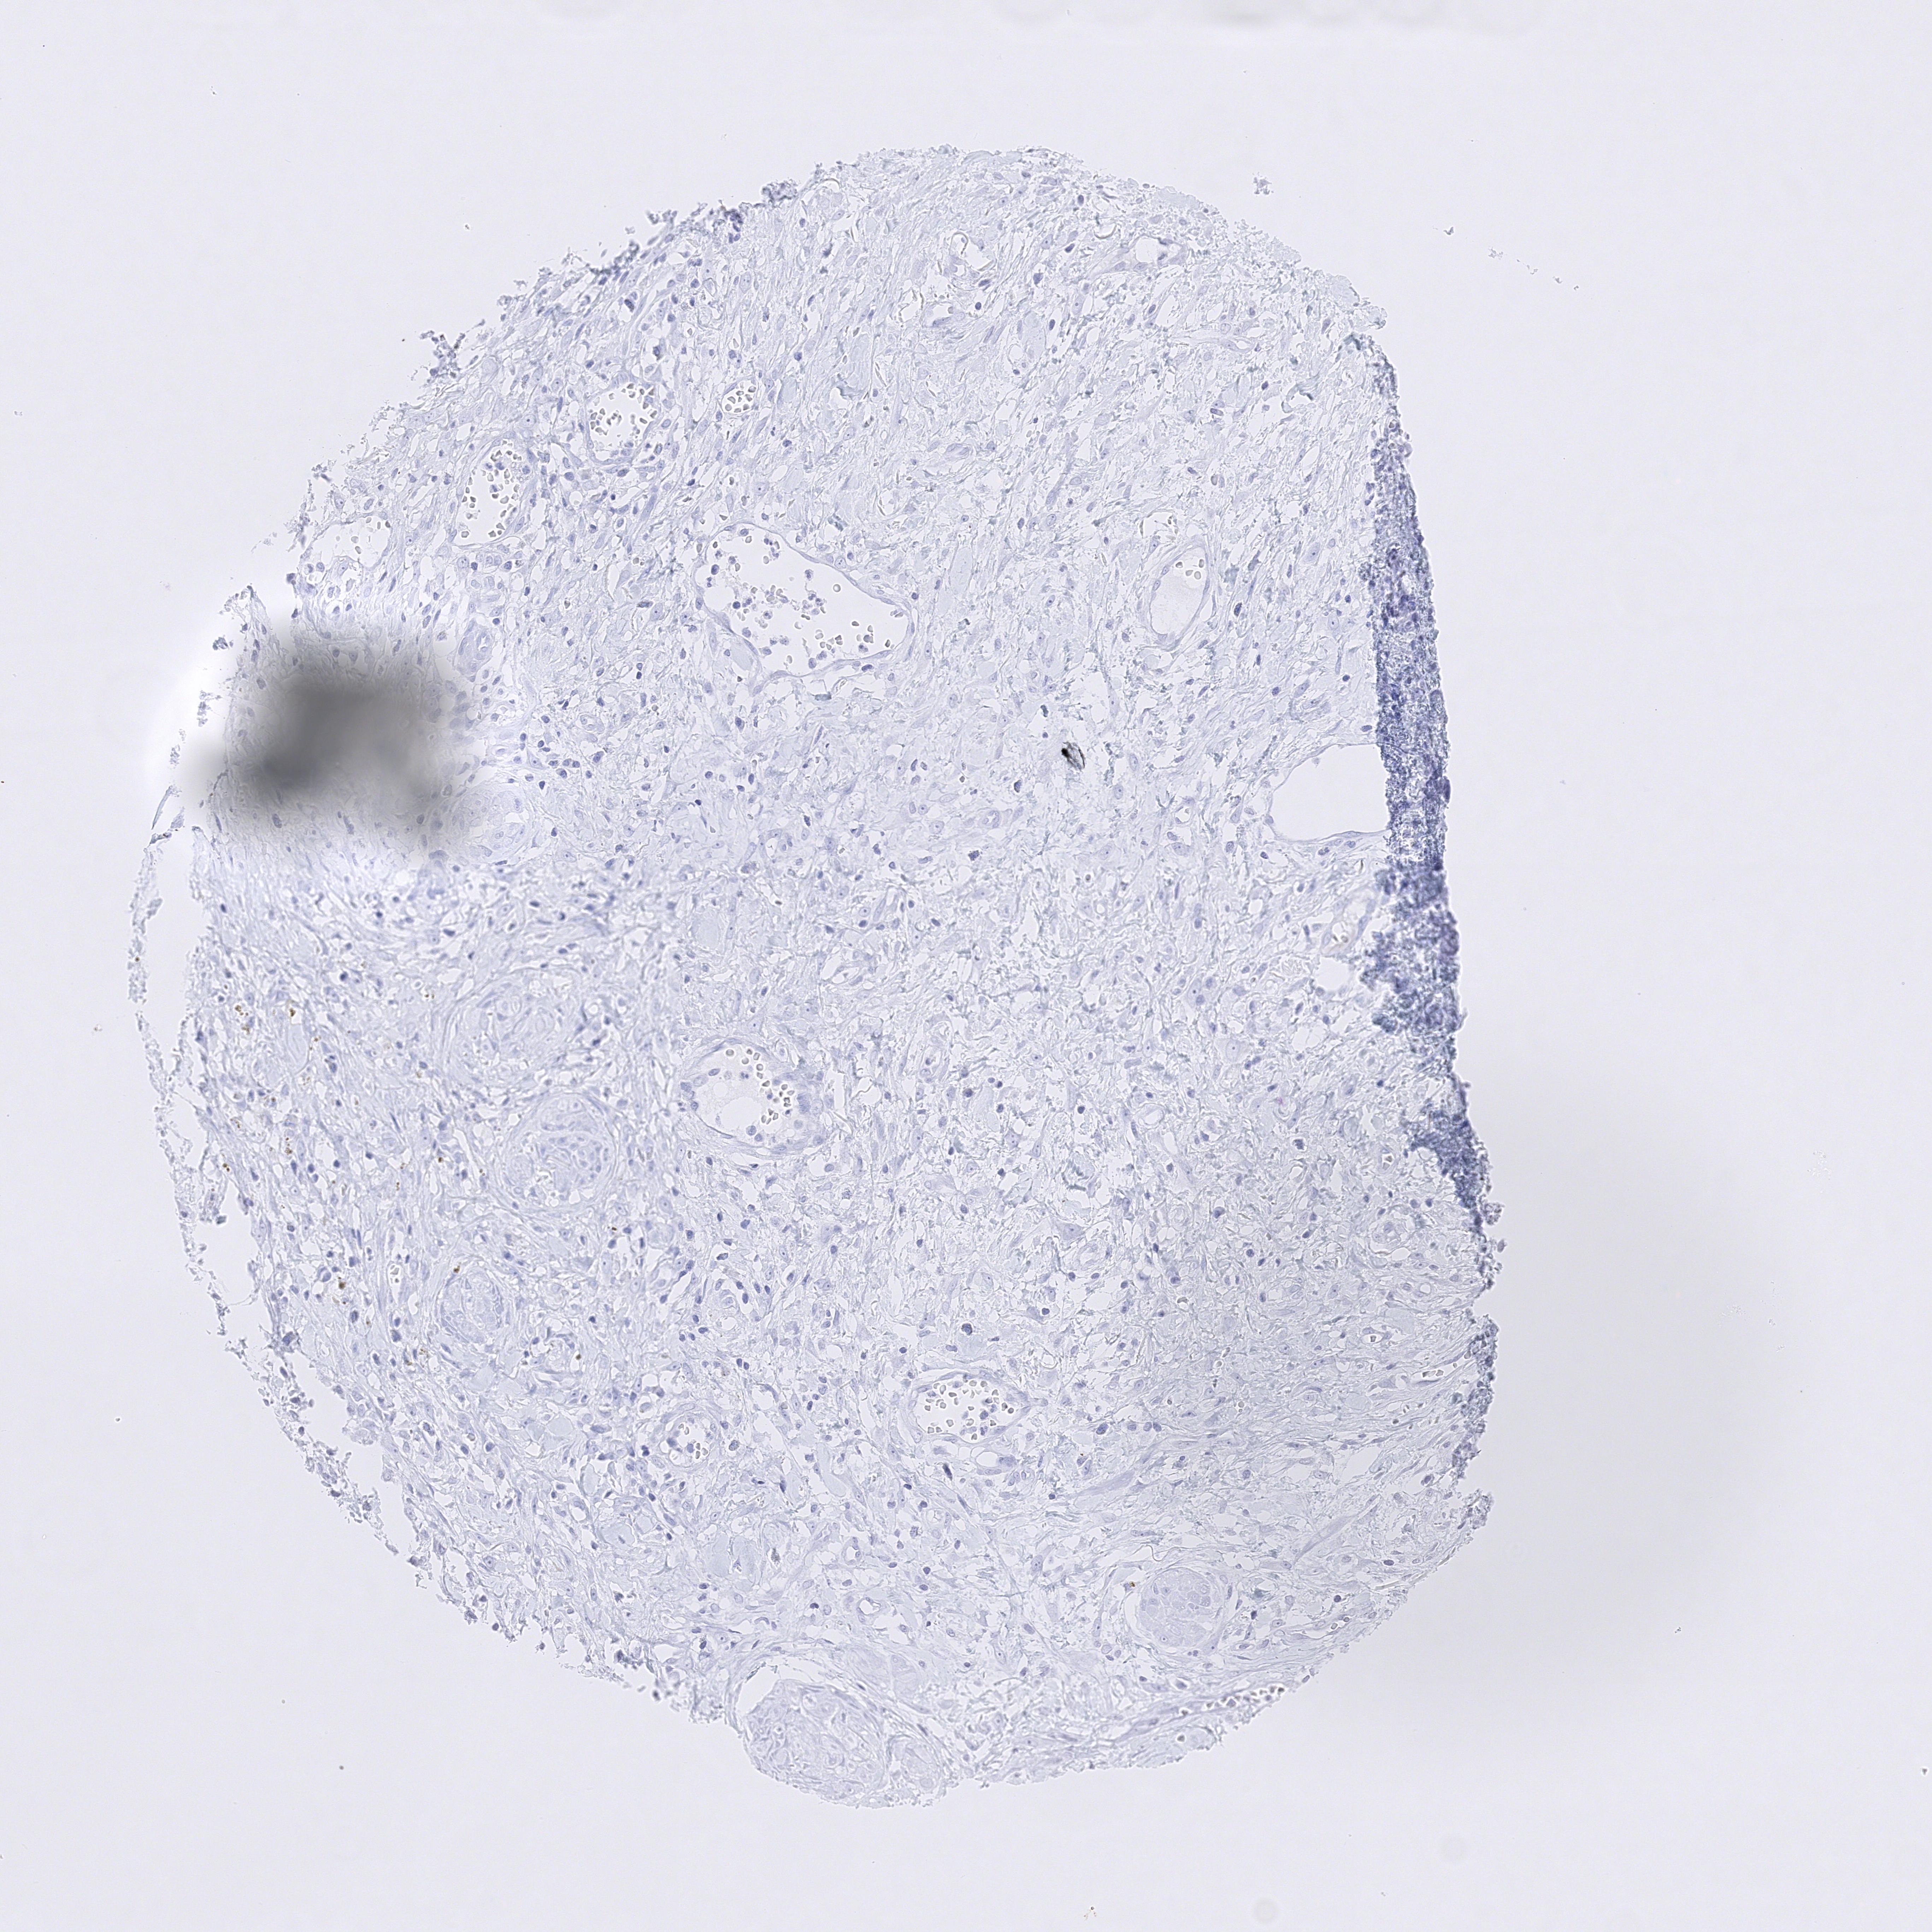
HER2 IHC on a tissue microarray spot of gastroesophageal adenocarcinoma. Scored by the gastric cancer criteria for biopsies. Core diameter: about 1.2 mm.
IHC score 0, defined as no group of 5 or more tumor cells with membrane staining. The result is negative.